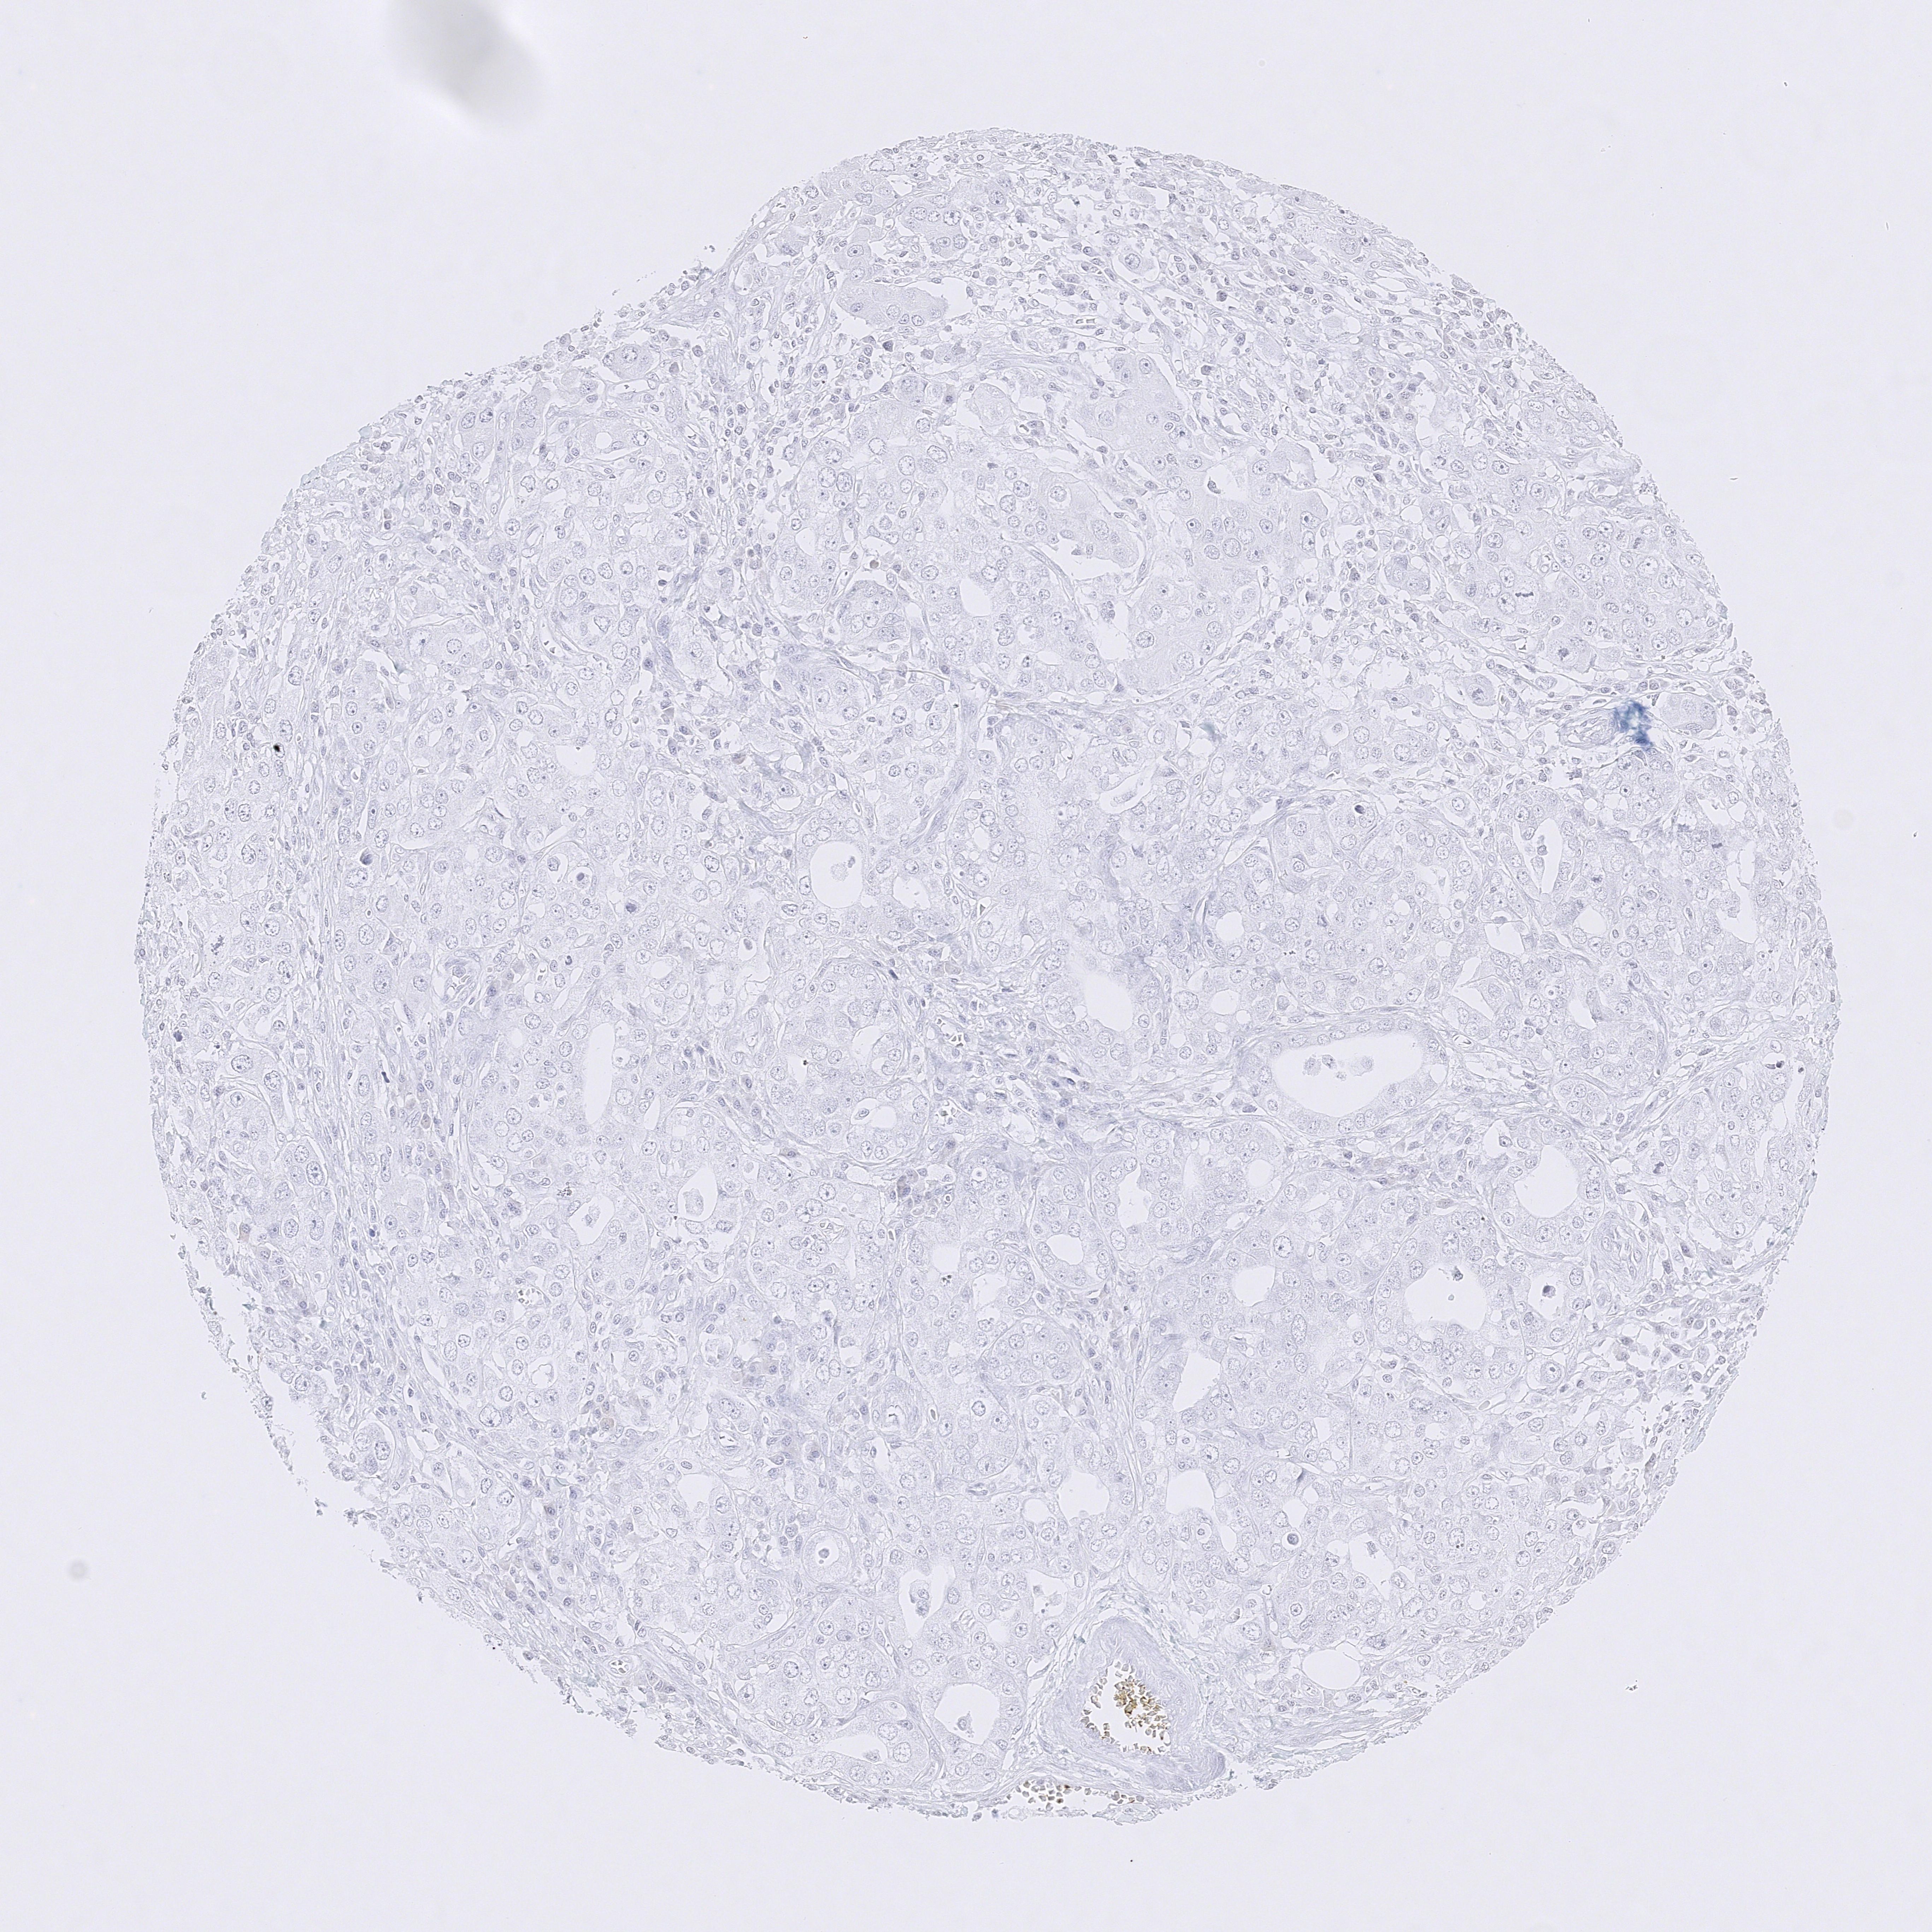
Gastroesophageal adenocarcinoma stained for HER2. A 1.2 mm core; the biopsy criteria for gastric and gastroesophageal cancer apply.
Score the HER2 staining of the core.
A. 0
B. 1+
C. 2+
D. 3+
A. 0